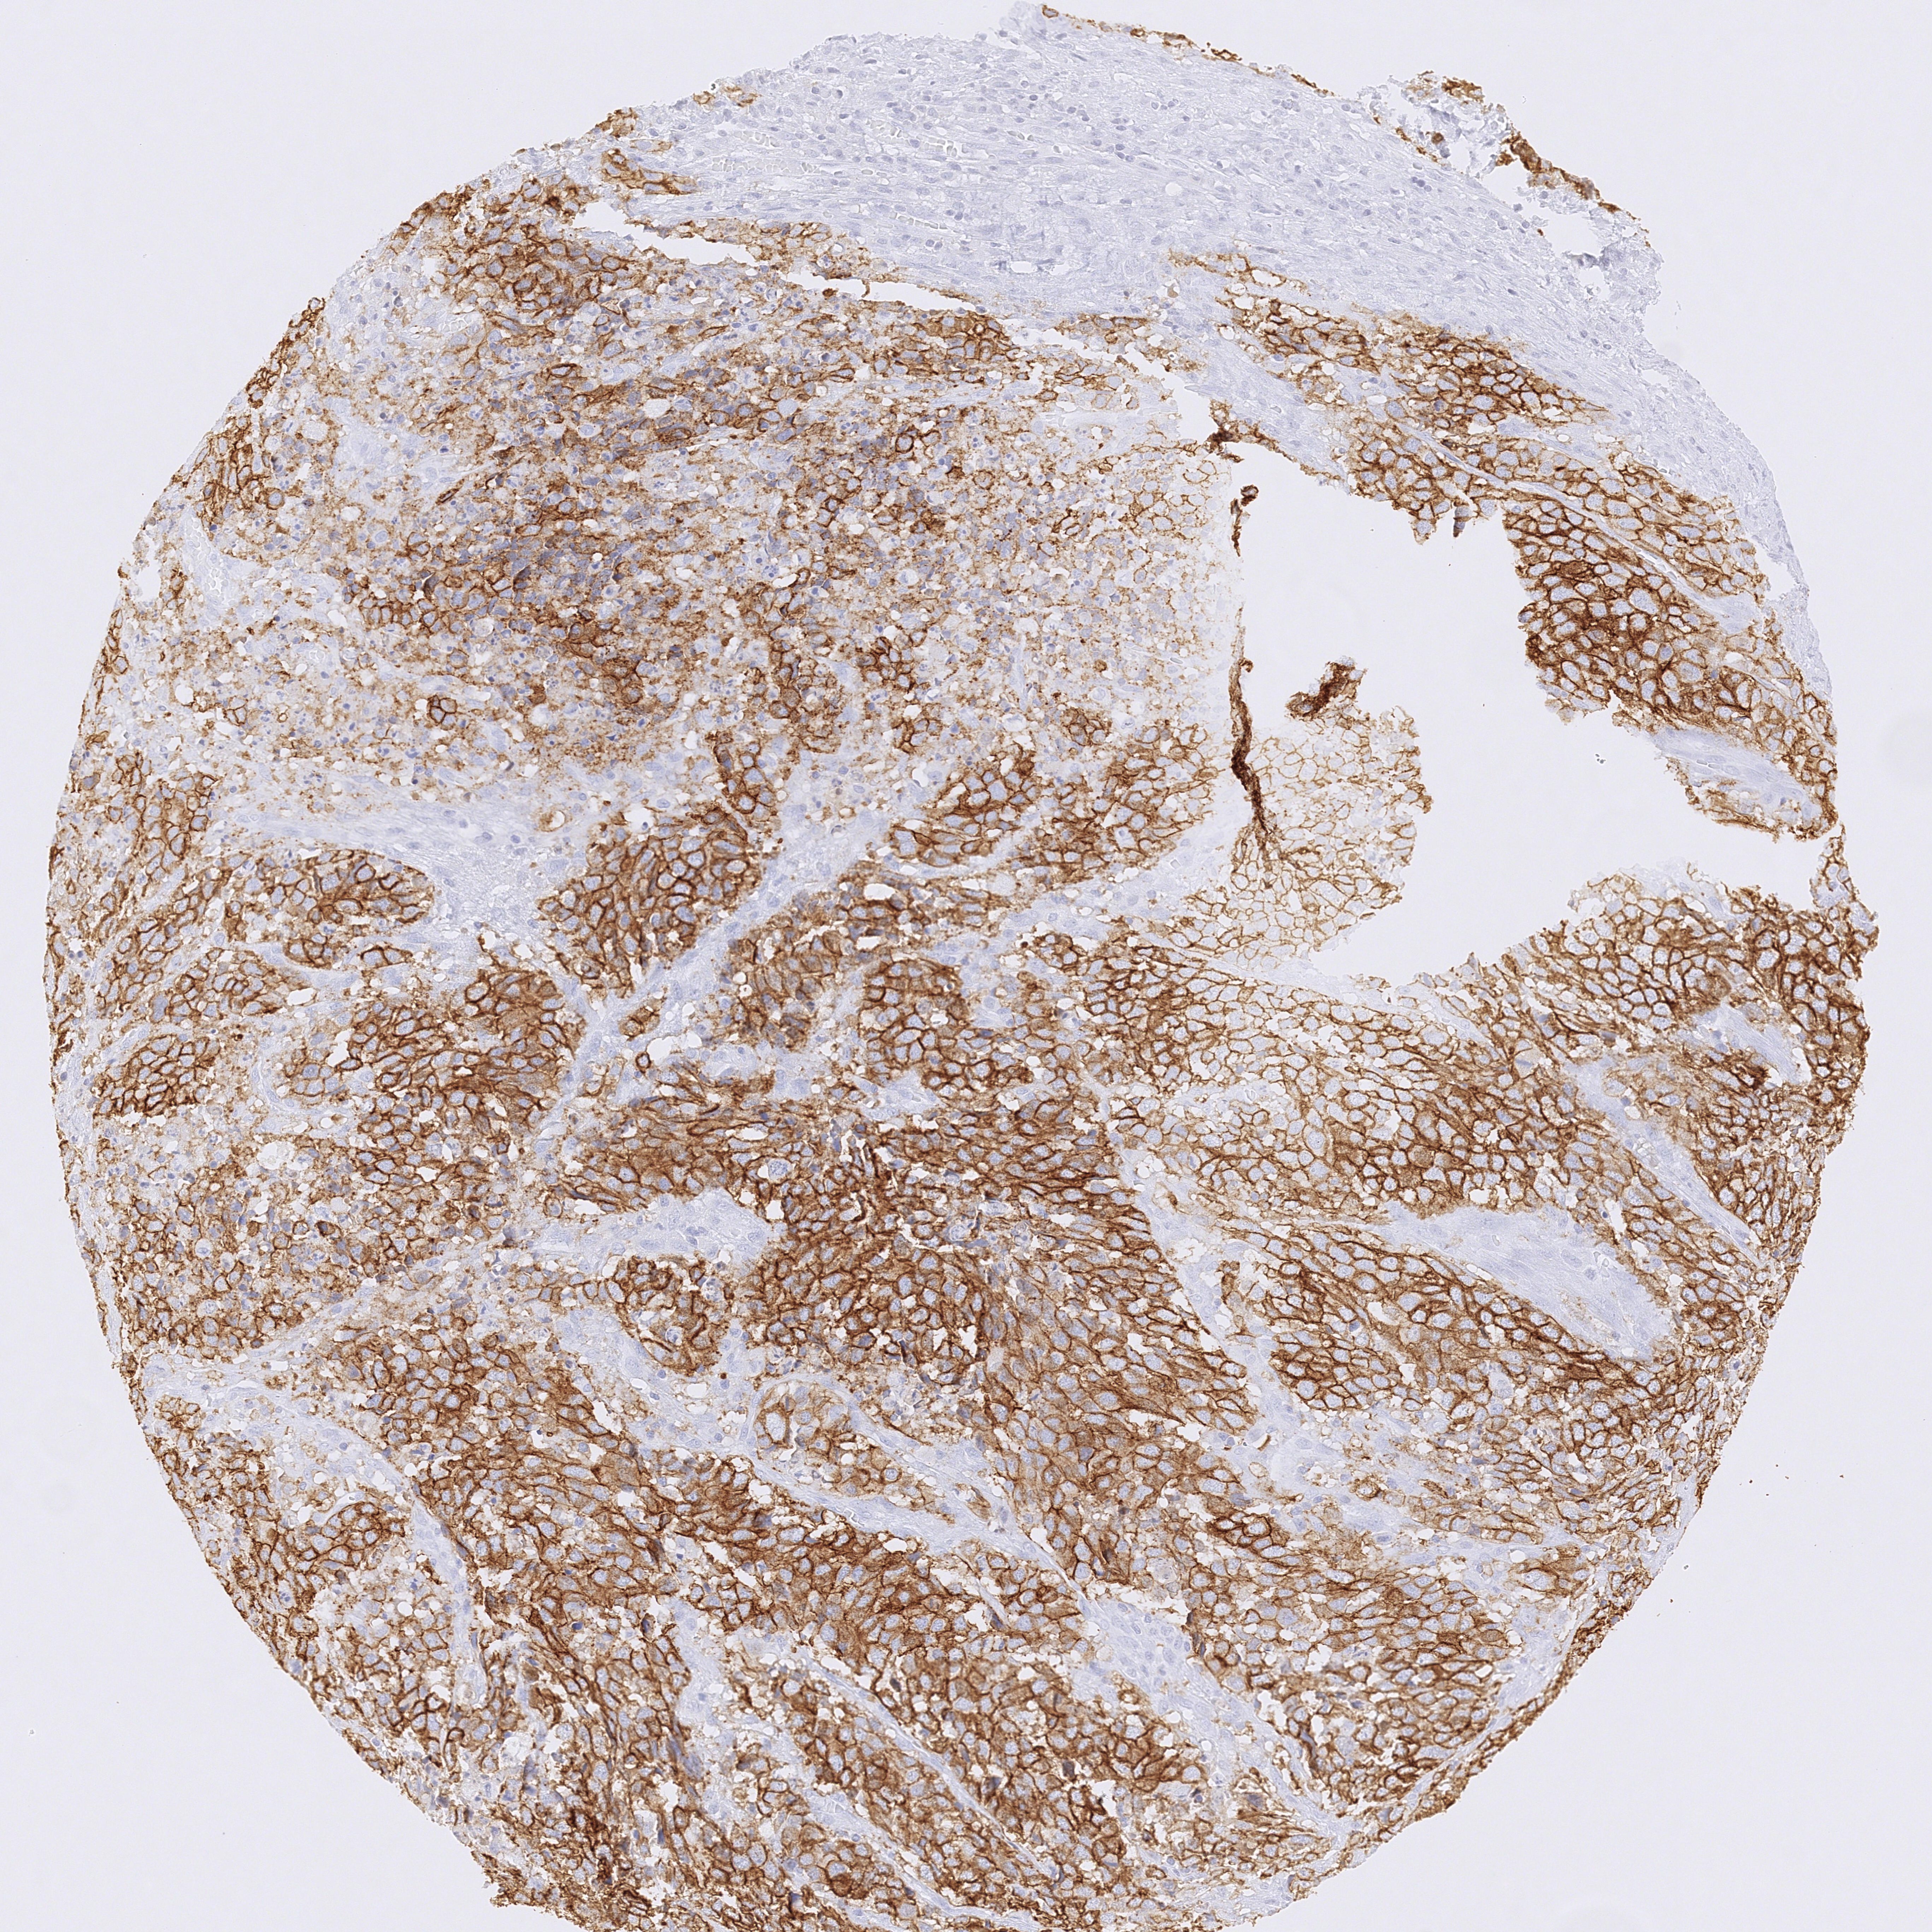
Tissue core of gastroesophageal adenocarcinoma, HER2 immunostain.
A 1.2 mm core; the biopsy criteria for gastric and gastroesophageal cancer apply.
IHC score: 3+ (positive).